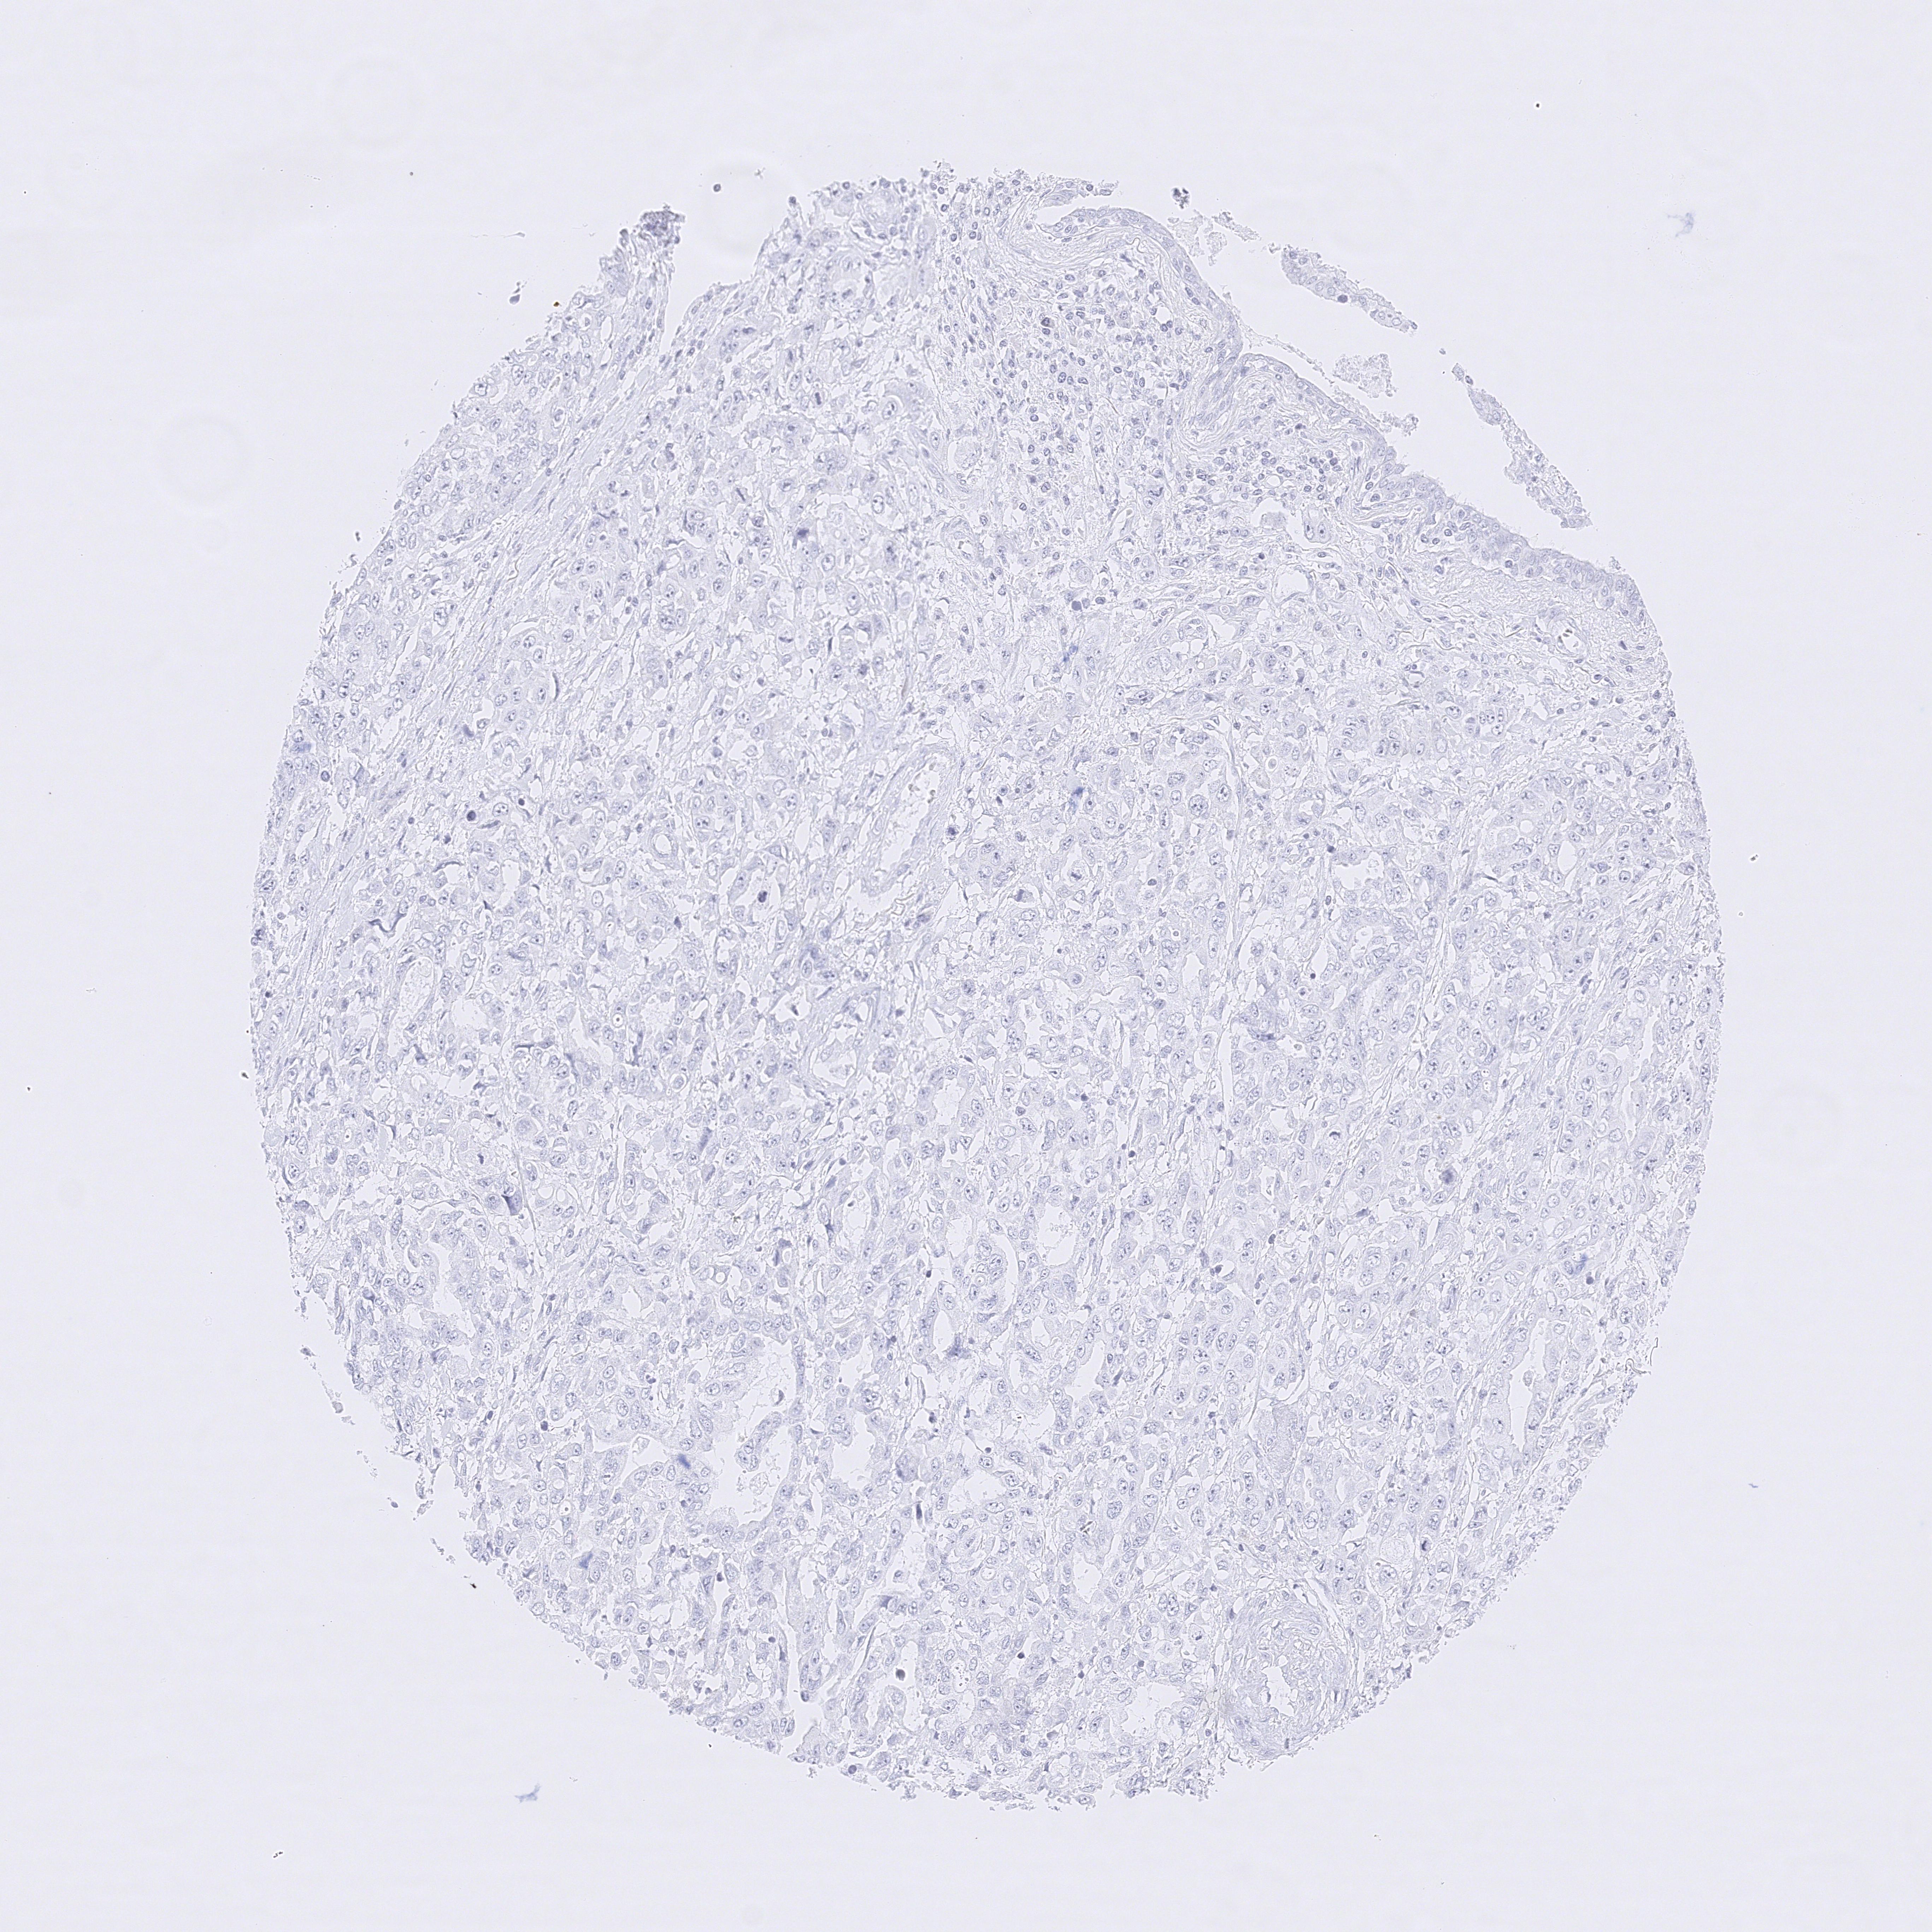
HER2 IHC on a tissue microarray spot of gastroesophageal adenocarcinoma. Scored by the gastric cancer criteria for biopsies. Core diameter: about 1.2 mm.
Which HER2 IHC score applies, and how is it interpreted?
HER2 score 0, negative.